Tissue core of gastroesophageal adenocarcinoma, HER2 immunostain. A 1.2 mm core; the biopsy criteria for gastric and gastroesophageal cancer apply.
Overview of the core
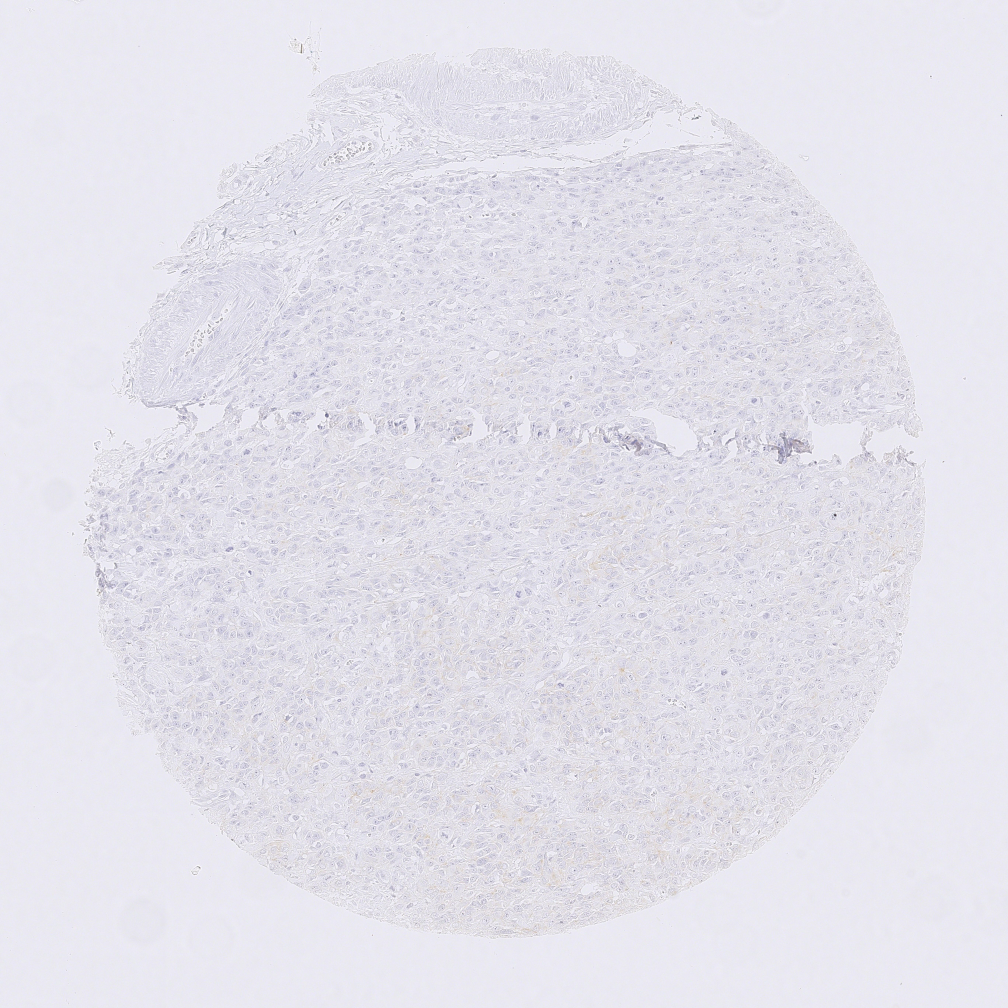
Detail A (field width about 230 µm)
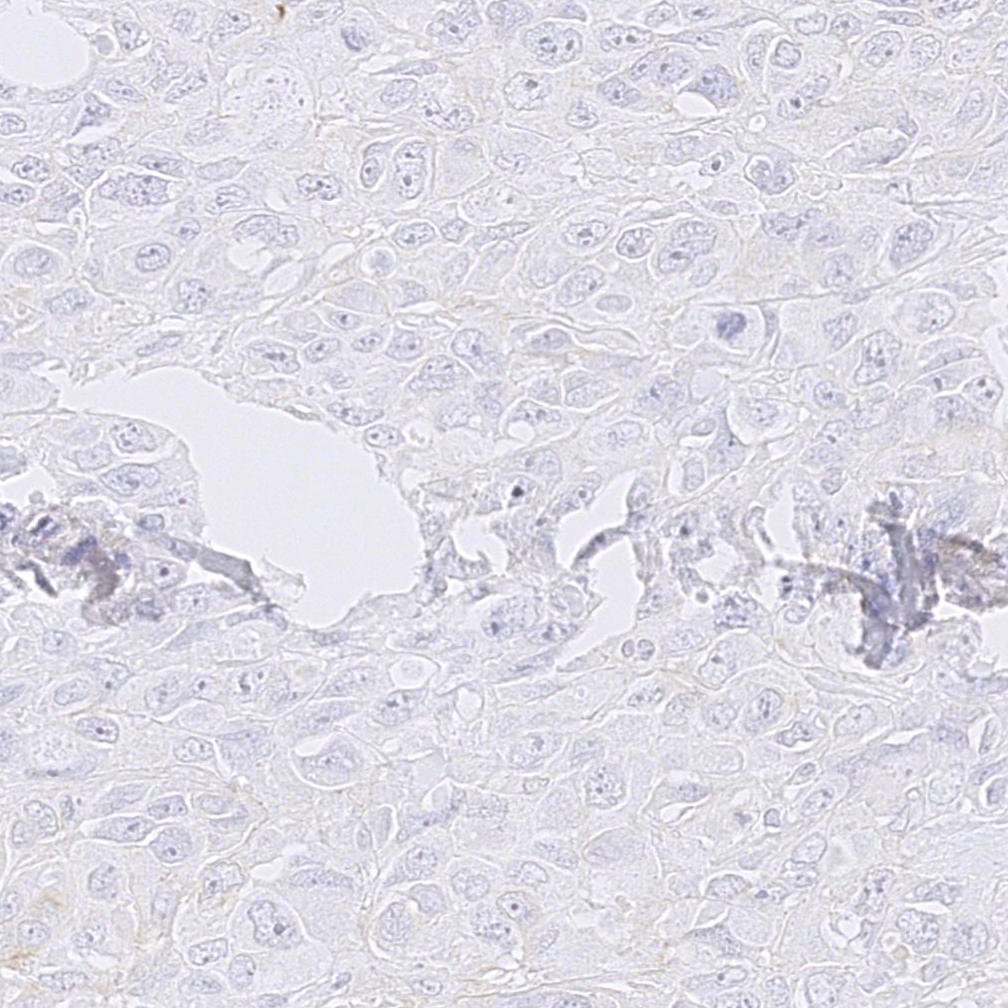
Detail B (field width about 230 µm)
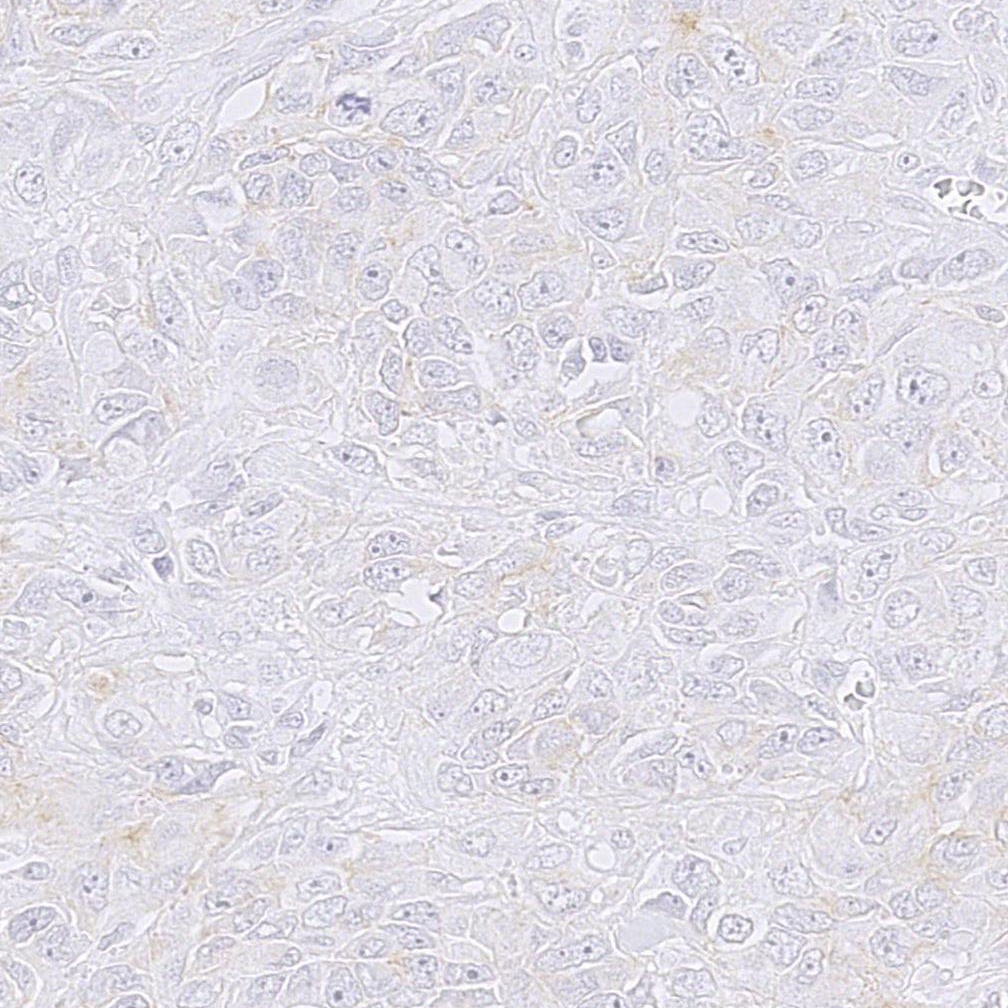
HER2 IHC score: 0
Interpretation: negative